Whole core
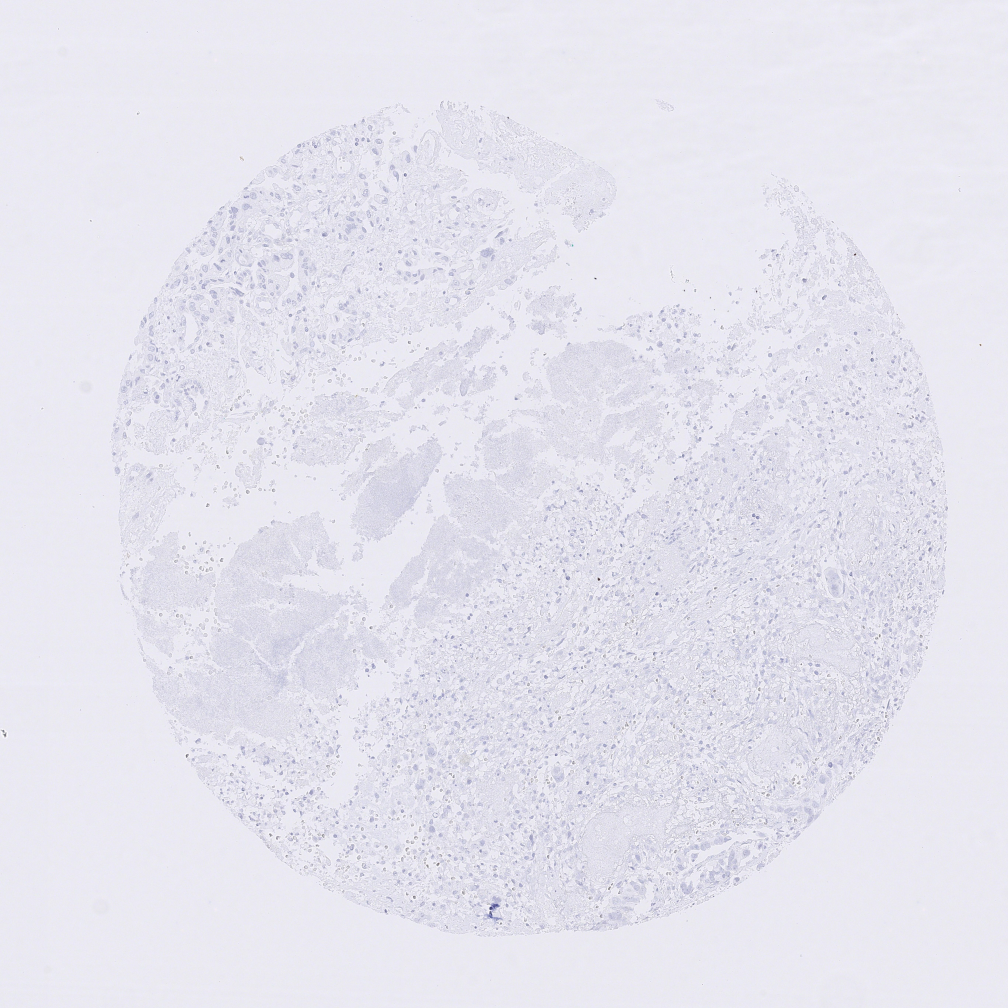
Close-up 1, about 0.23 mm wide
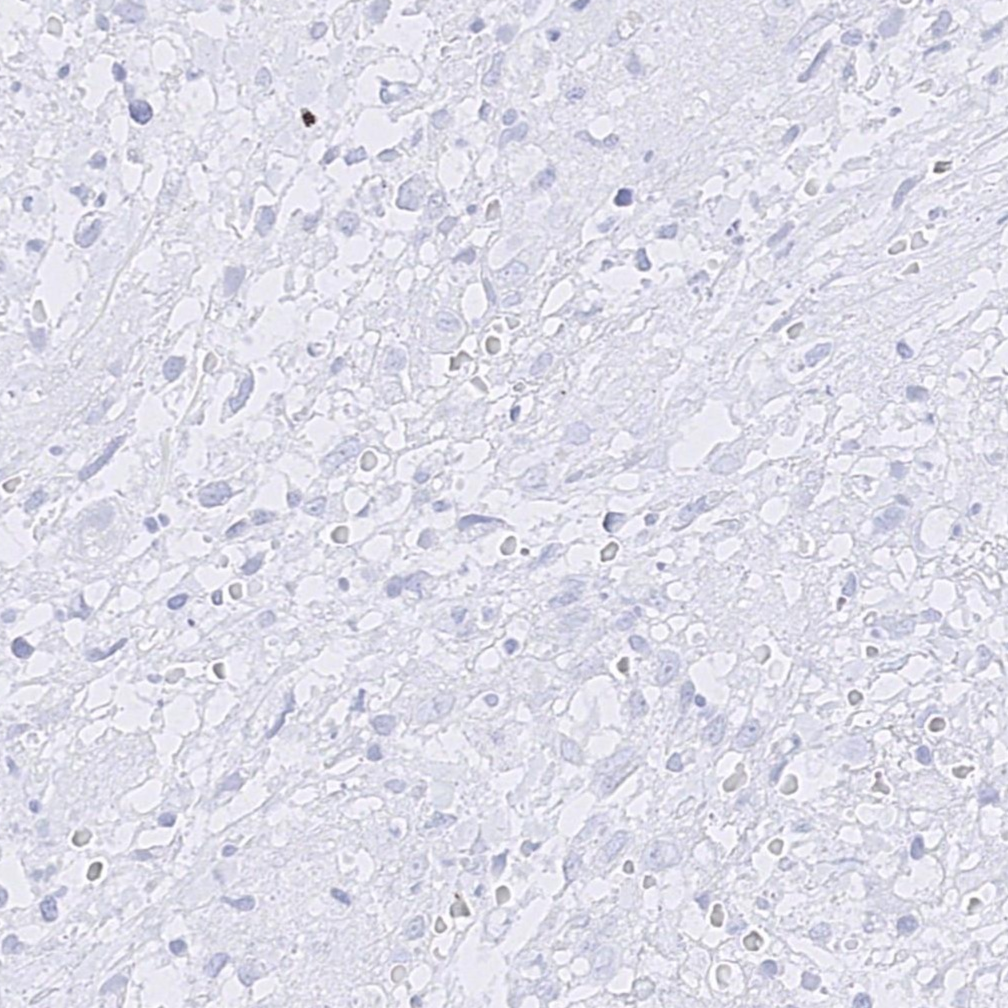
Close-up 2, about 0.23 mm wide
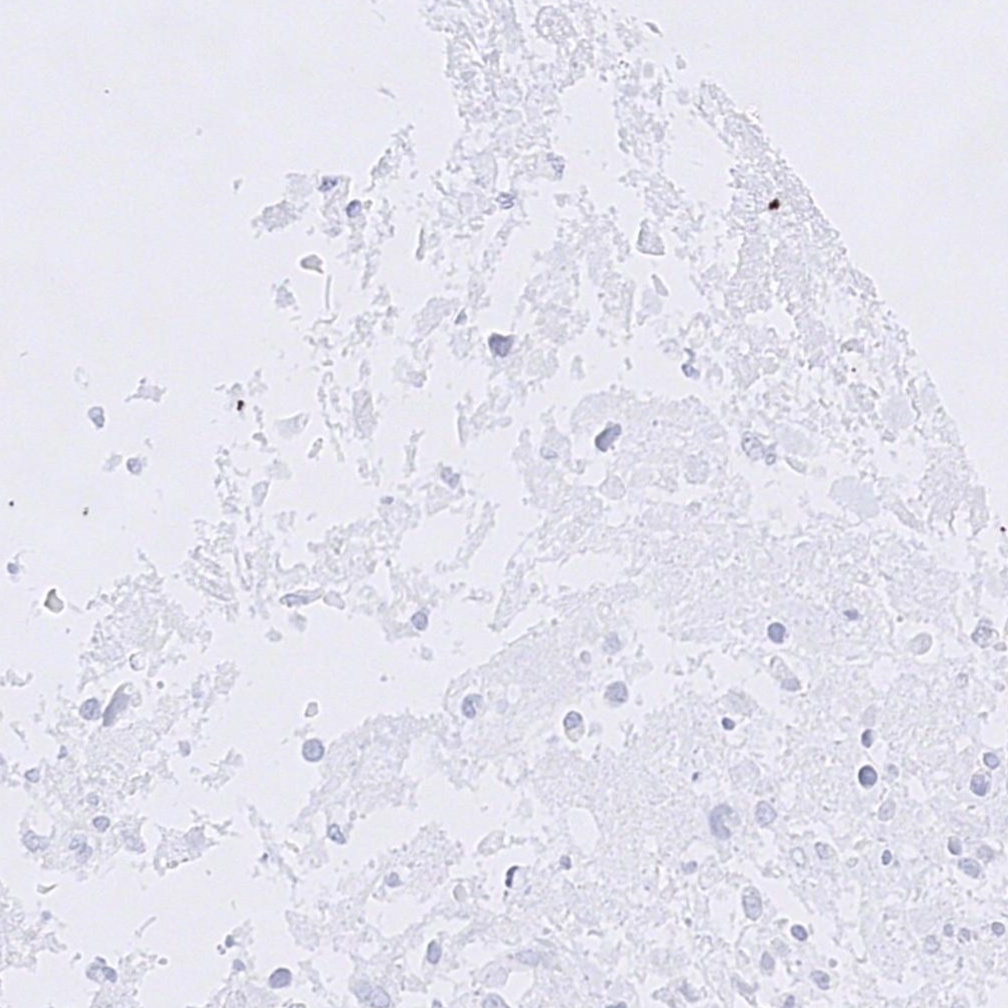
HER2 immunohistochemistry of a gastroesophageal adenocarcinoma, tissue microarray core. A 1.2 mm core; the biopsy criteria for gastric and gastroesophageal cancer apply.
{"her2_score": "0", "interpretation": "negative"}